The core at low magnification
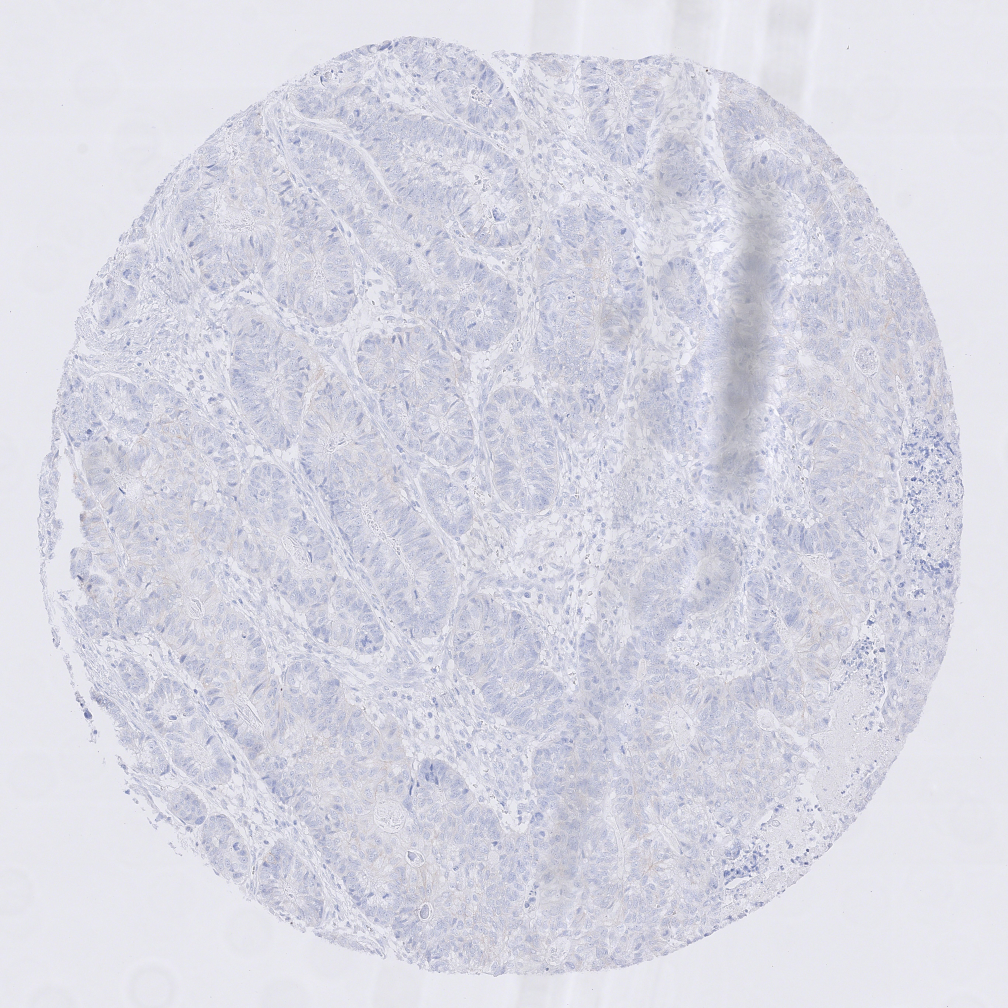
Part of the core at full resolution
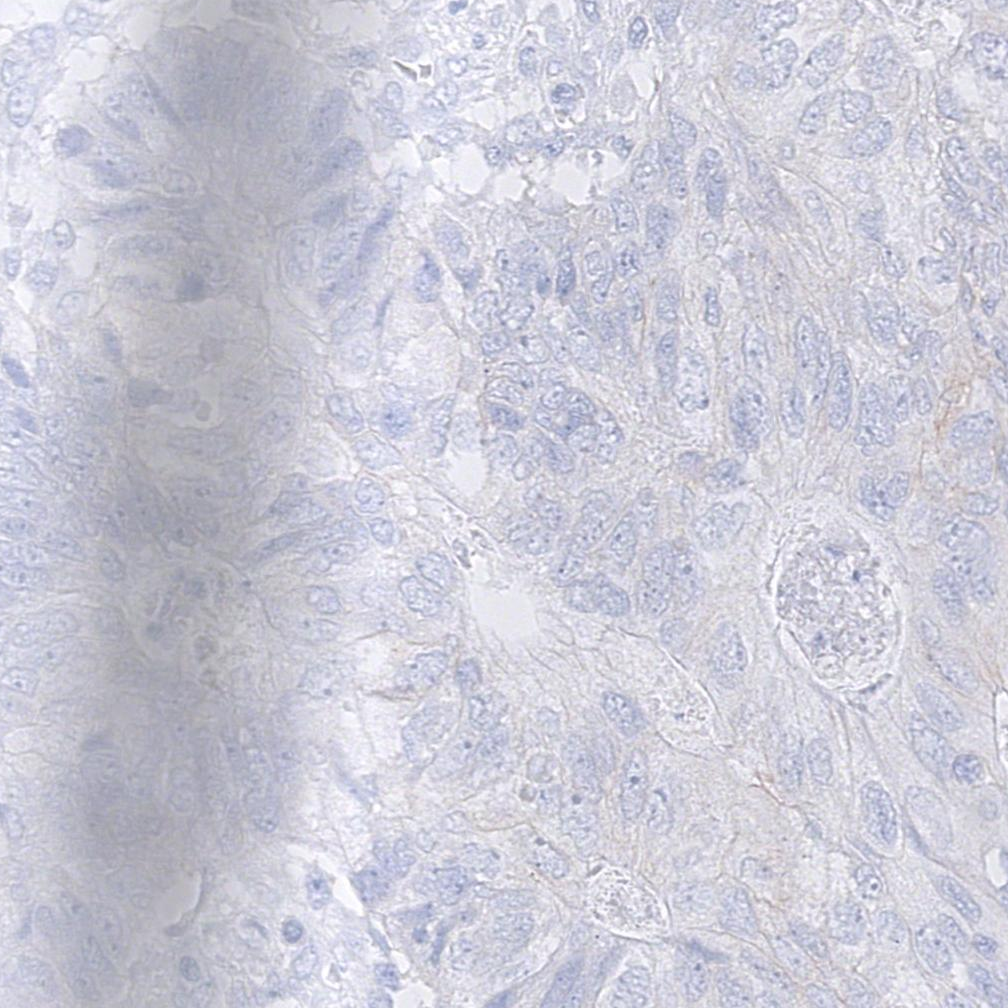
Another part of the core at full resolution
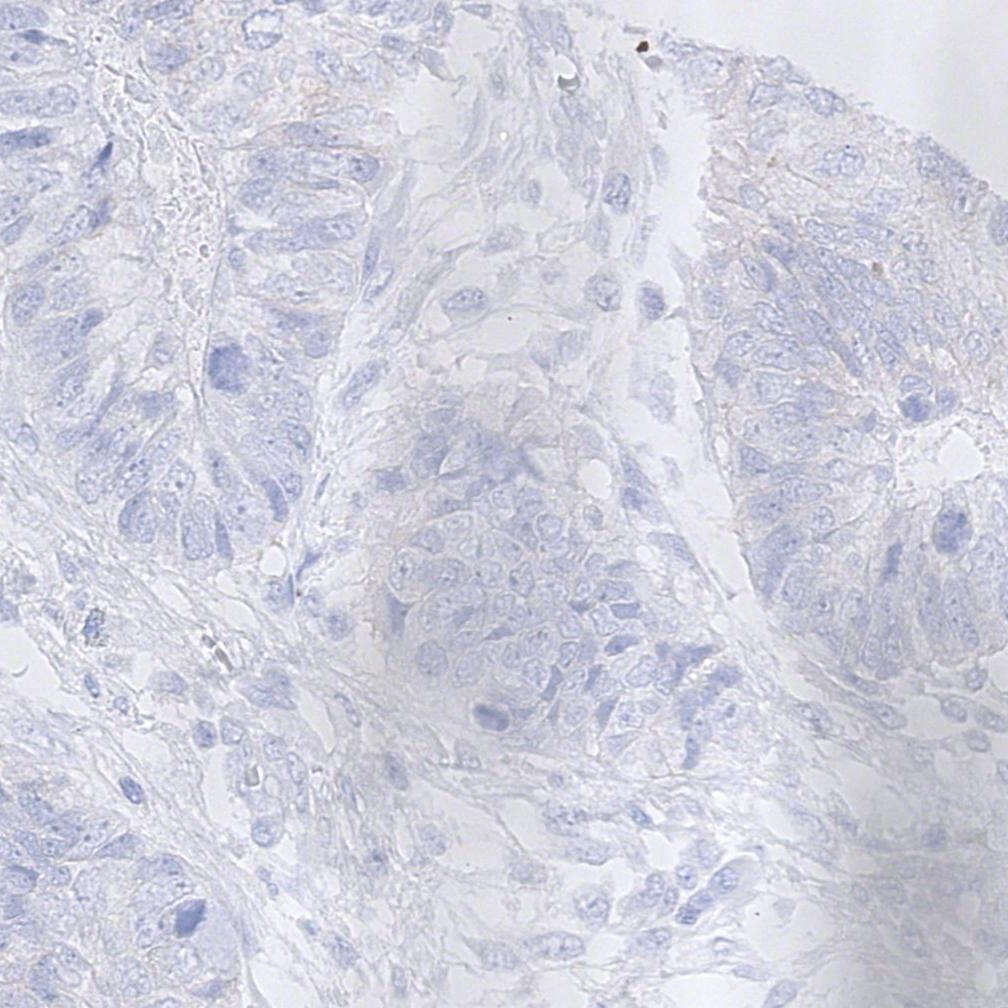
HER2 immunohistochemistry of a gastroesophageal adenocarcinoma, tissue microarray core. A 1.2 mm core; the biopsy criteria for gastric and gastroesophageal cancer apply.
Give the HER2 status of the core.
The core is HER2-negative.